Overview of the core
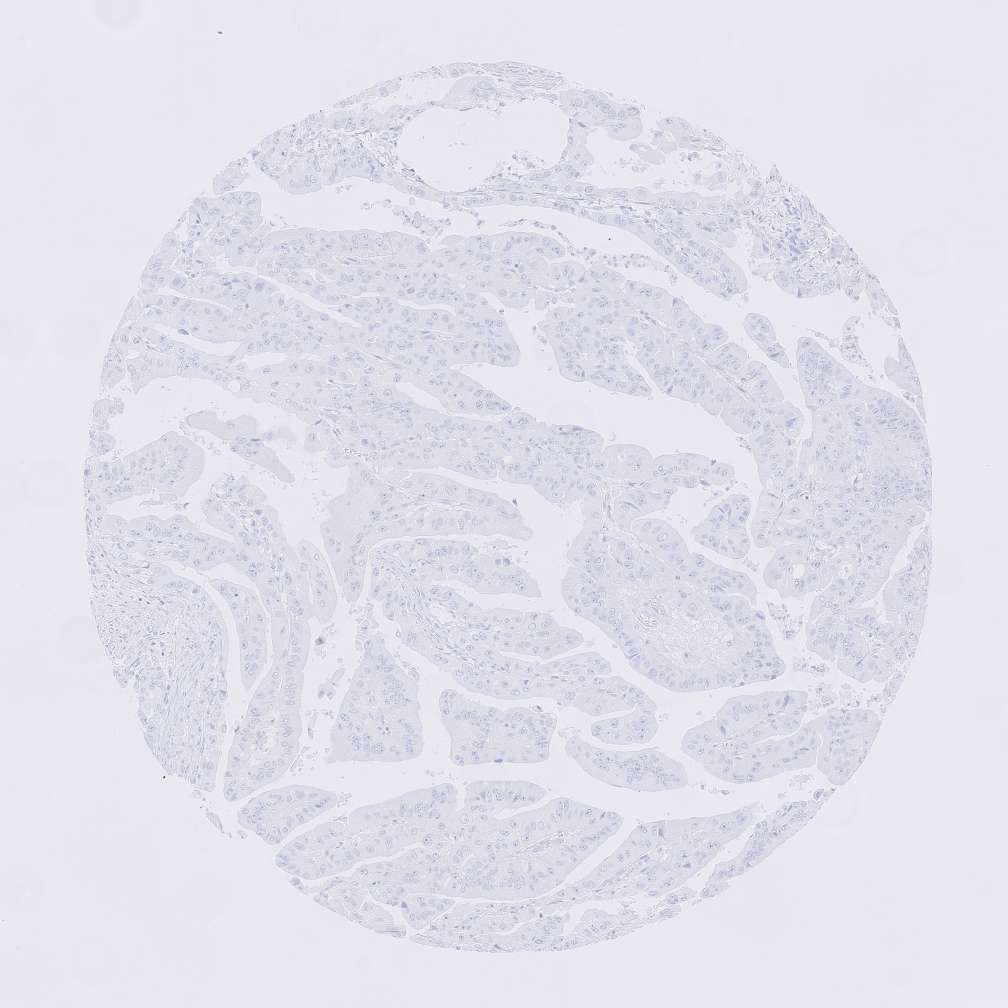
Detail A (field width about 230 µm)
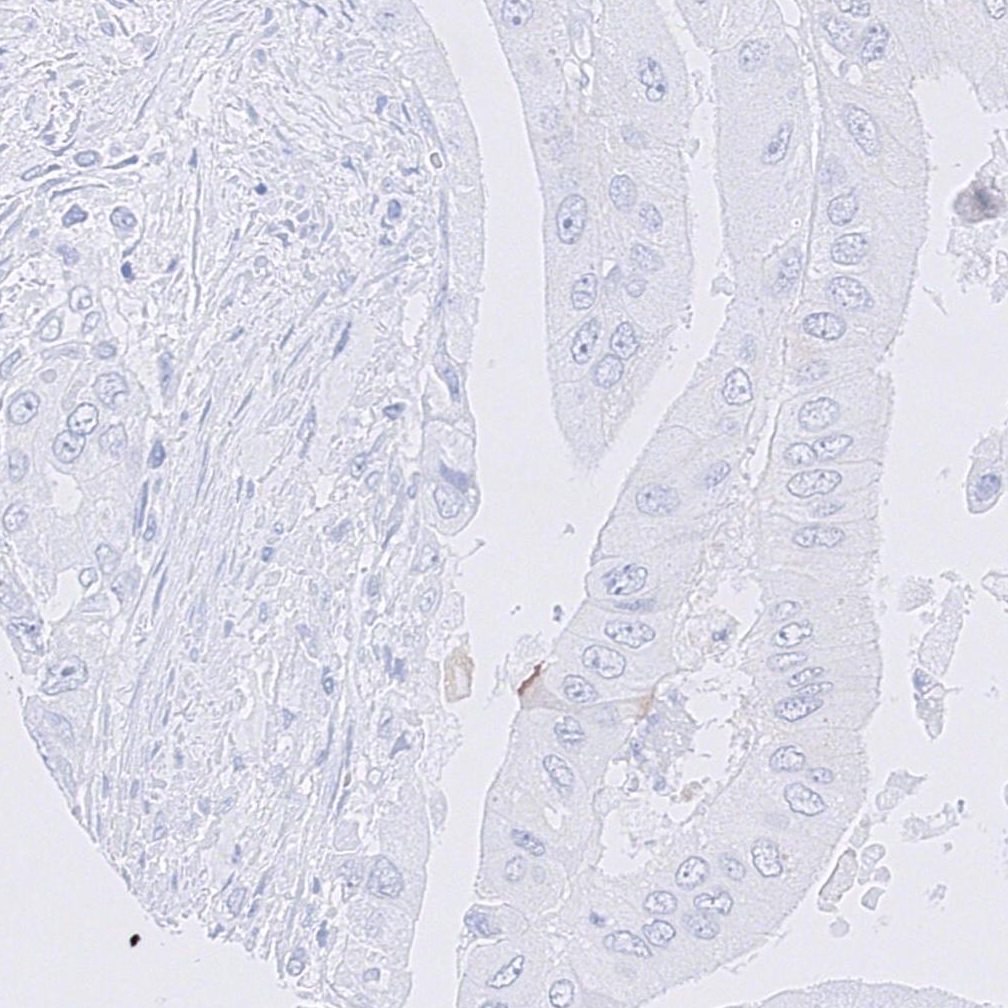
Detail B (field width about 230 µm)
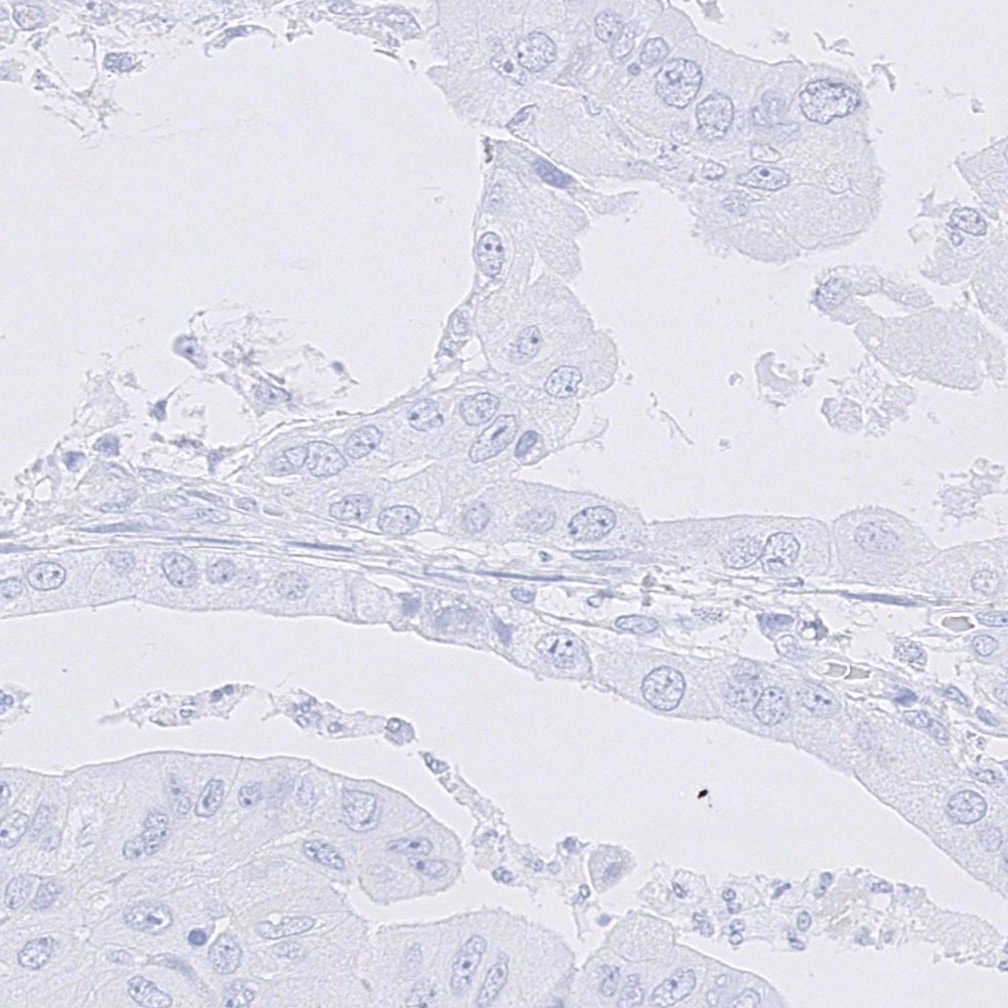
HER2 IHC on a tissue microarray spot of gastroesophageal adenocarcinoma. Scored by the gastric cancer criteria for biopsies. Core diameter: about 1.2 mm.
Score 0, which is negative.